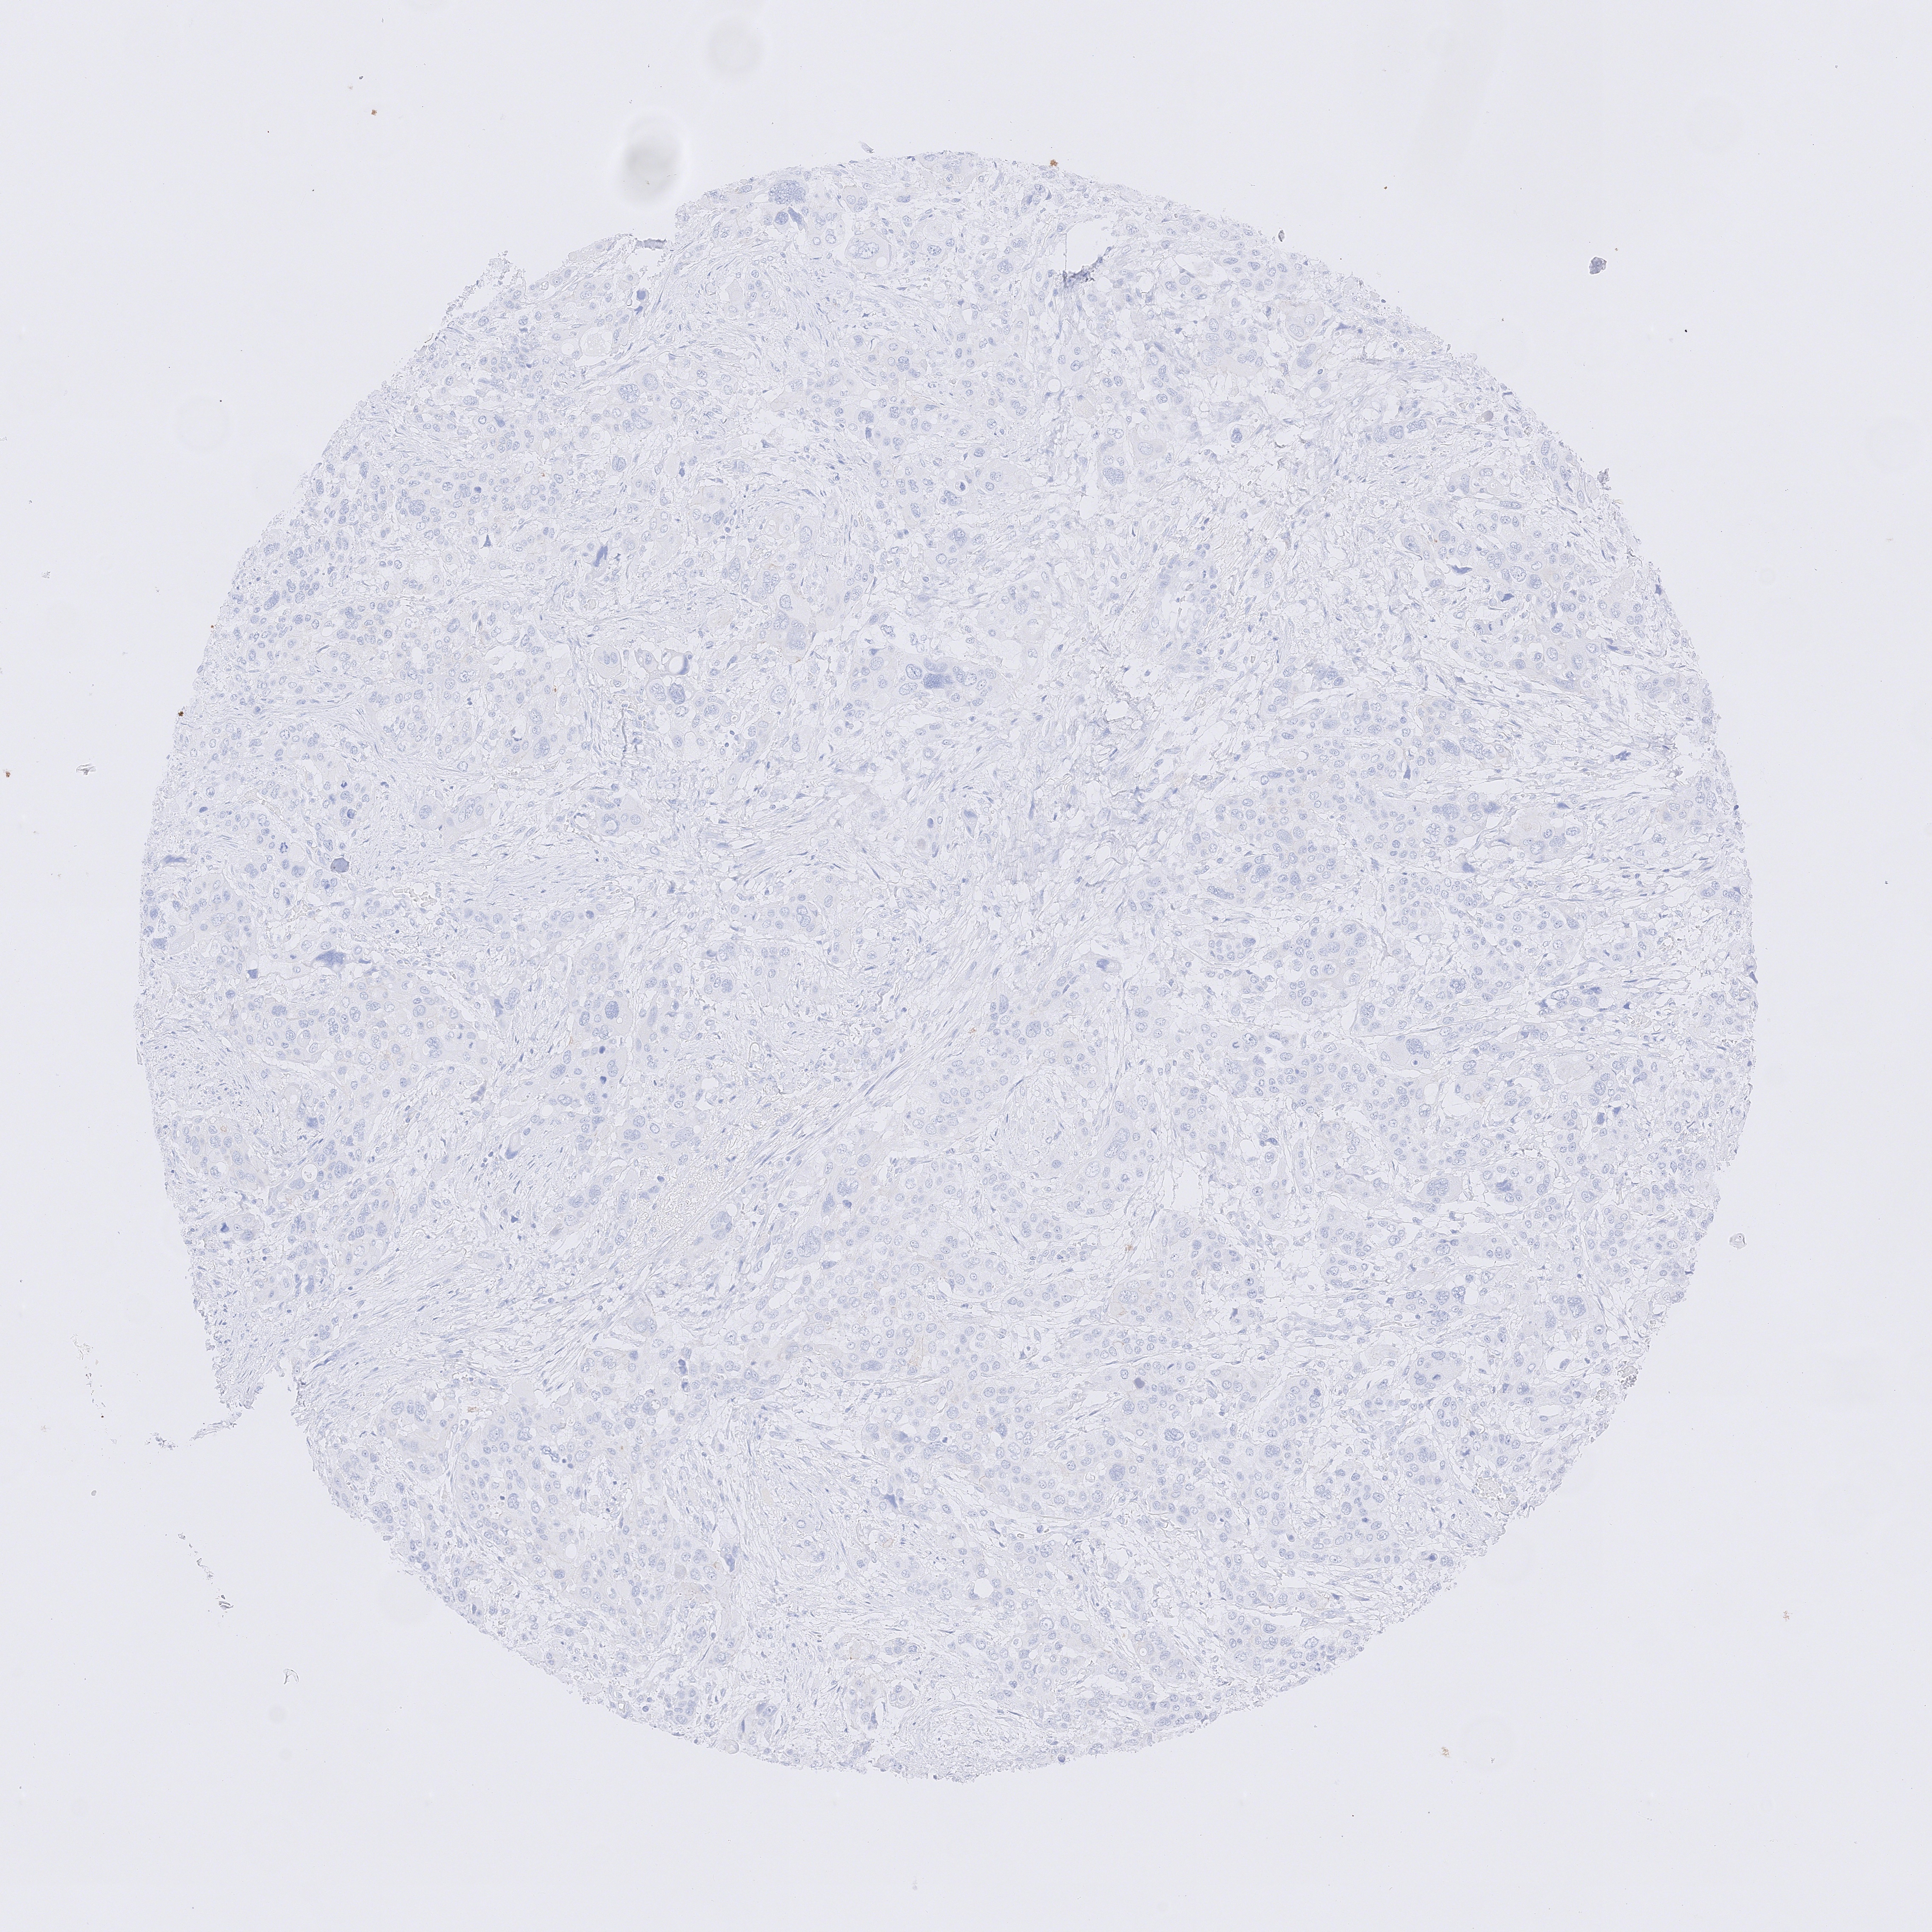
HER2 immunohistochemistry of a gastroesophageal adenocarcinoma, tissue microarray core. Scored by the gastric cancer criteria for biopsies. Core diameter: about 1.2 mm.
This core's HER2 status is negative.